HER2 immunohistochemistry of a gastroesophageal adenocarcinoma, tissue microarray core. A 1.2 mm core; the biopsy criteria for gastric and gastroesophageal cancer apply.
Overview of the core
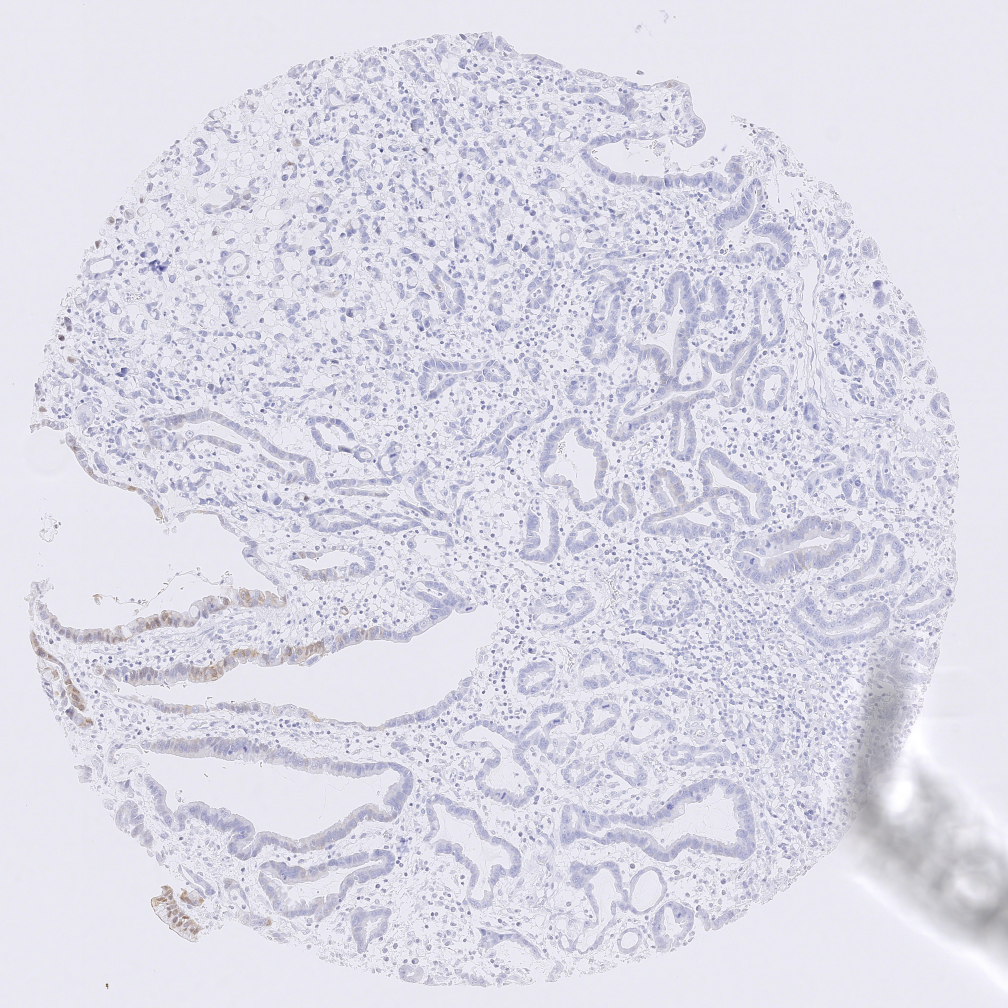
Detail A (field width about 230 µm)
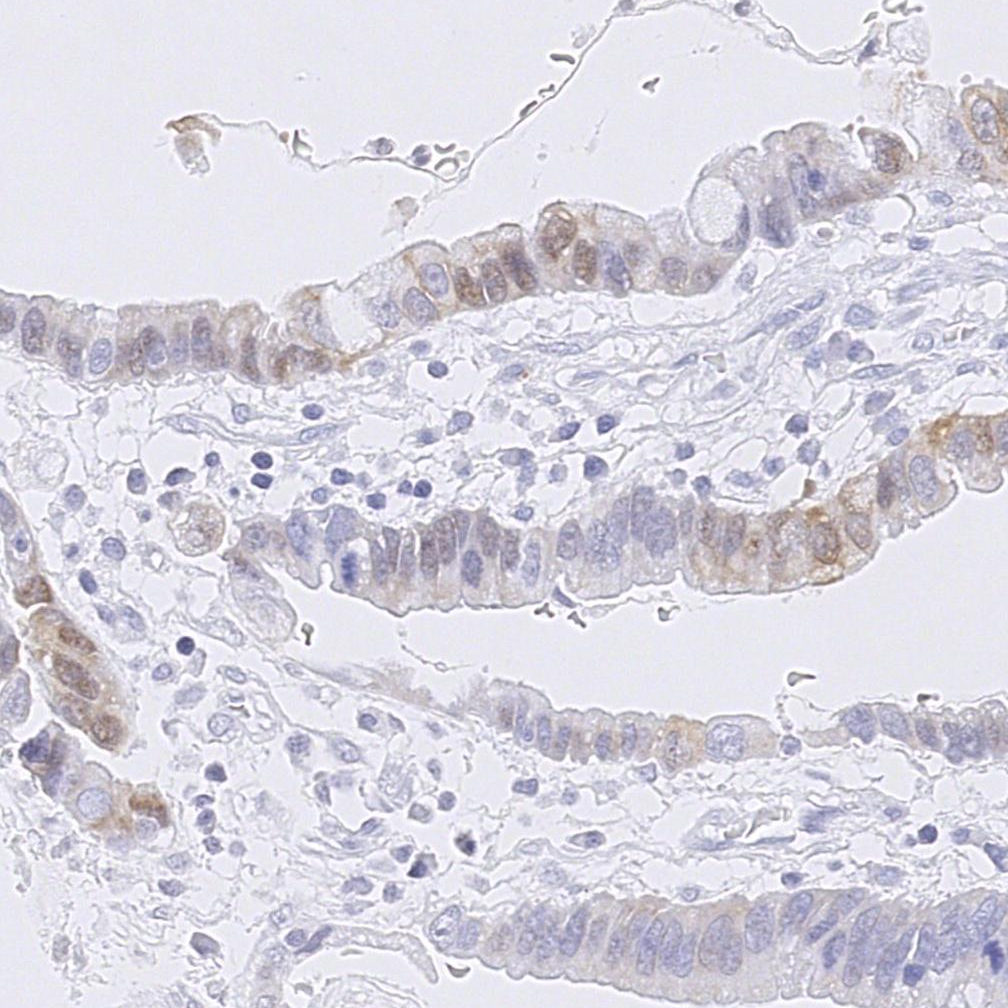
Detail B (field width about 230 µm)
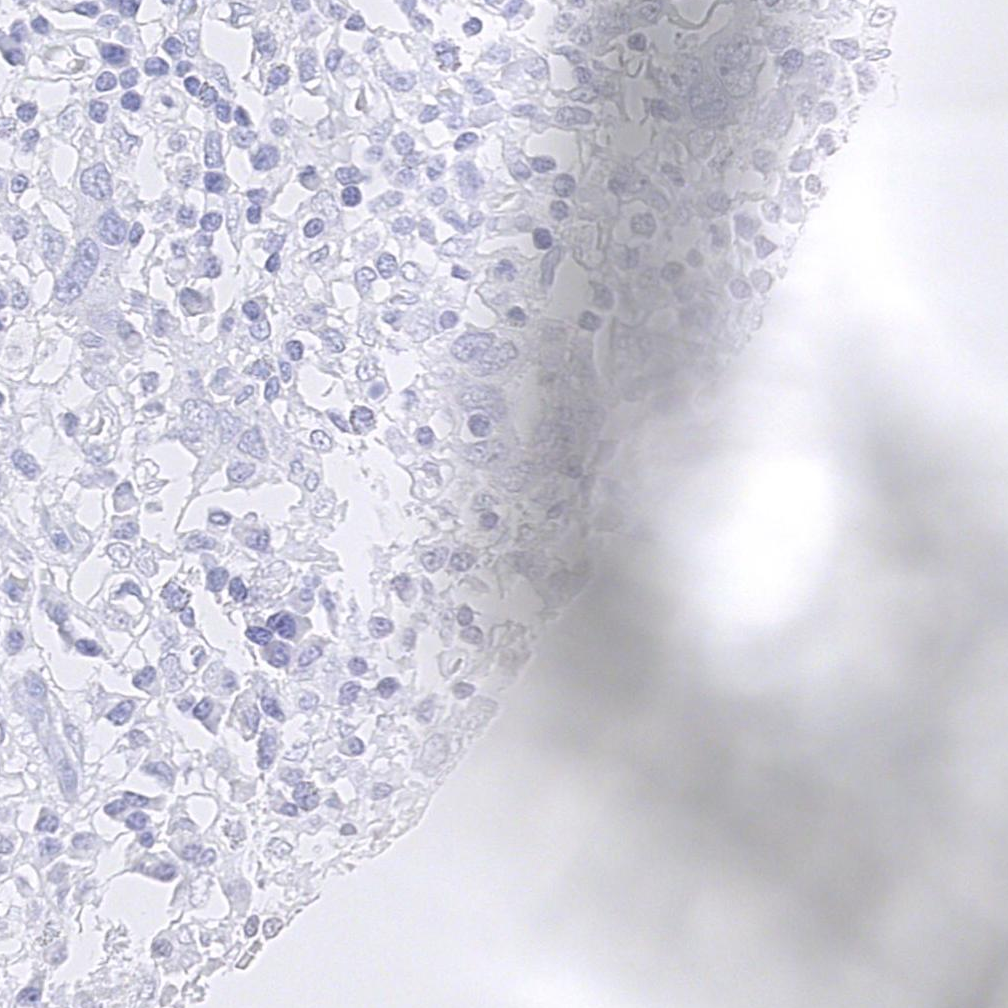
IHC score: 0
Interpretation: negative